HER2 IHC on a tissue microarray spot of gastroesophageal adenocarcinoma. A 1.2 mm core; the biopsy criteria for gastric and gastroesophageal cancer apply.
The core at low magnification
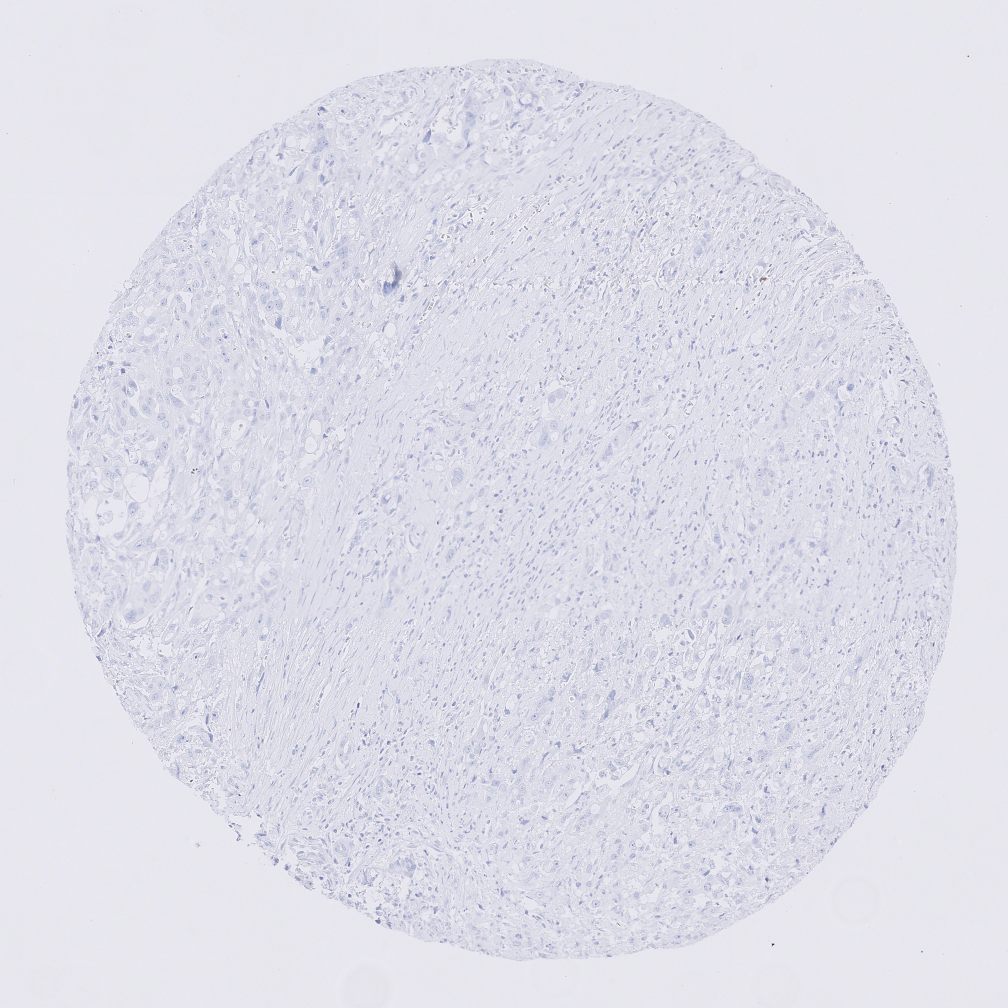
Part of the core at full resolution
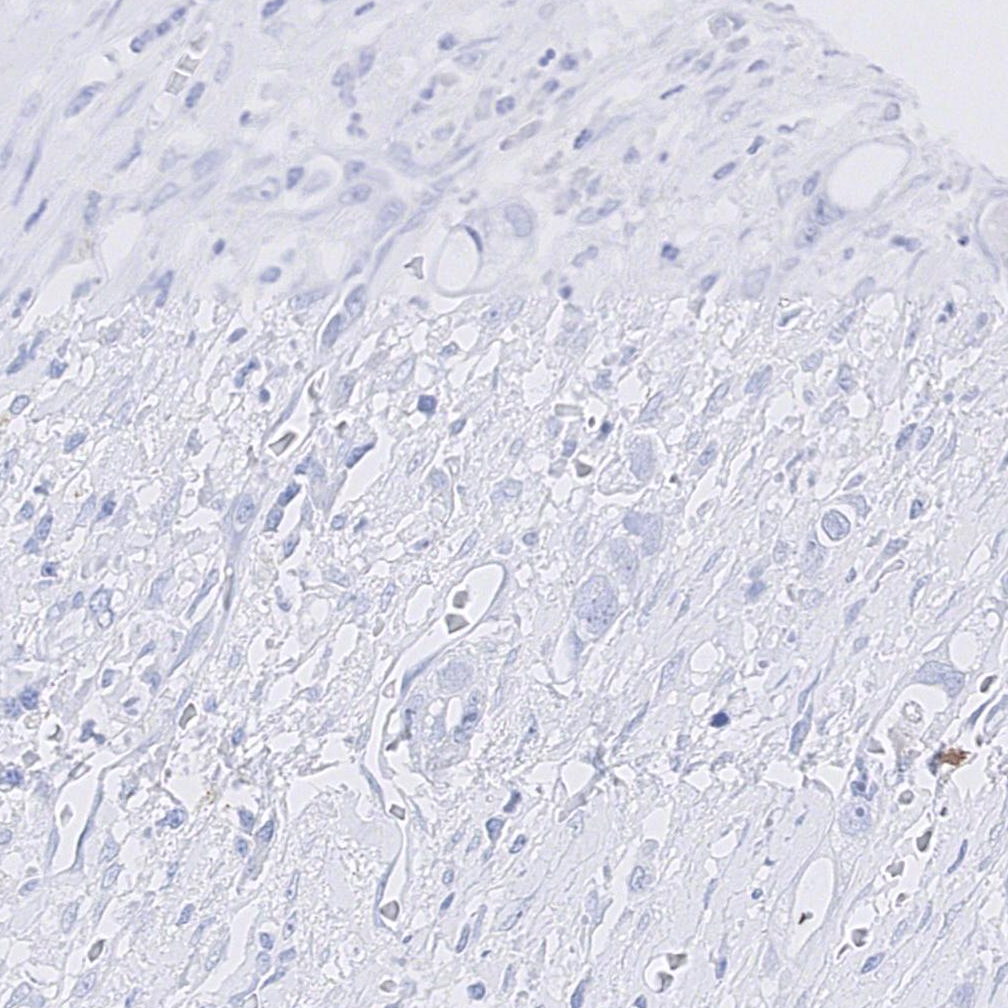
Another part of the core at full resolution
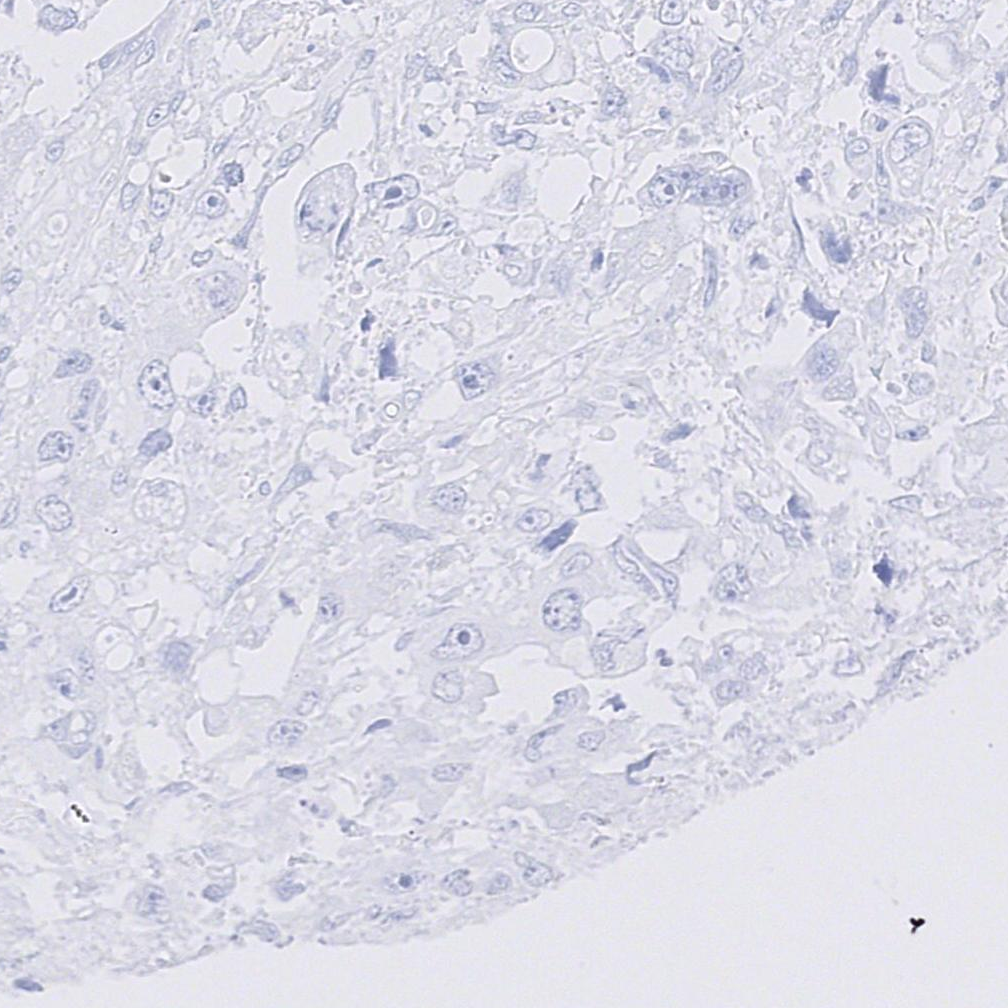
Score 0, which is negative.